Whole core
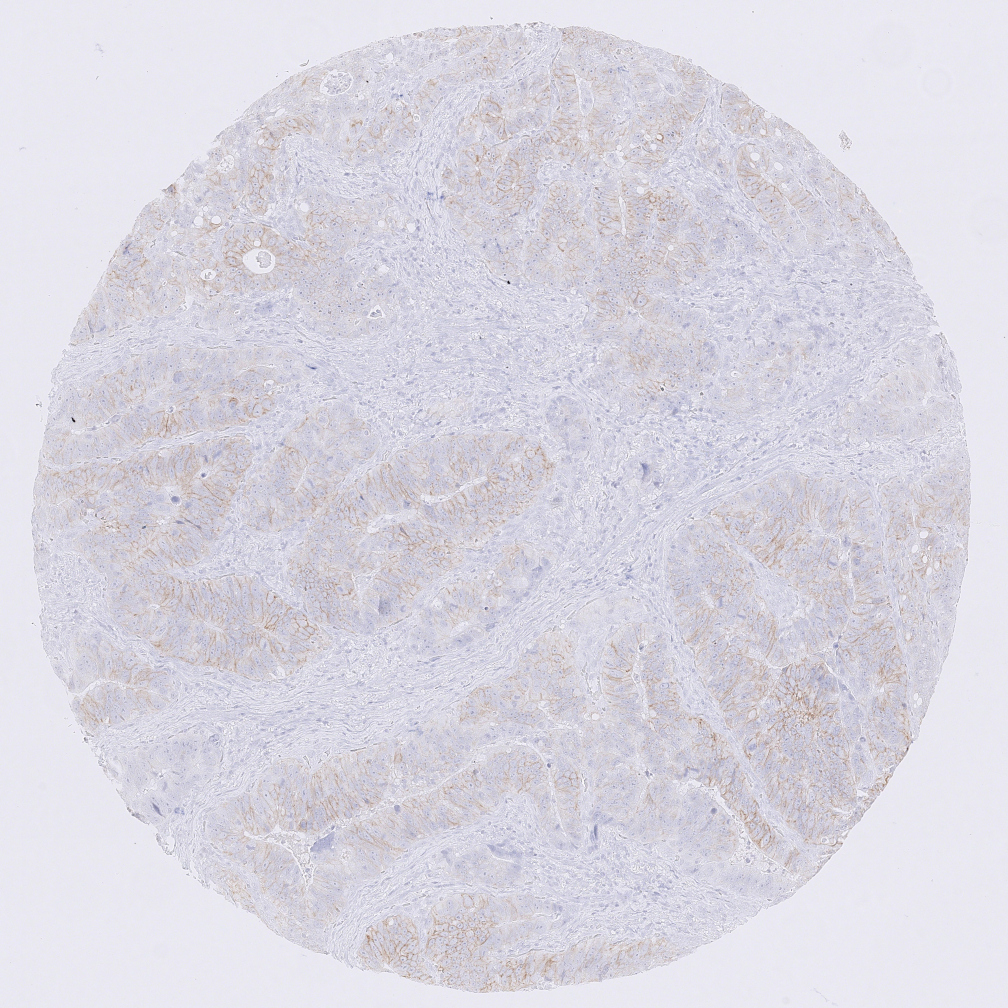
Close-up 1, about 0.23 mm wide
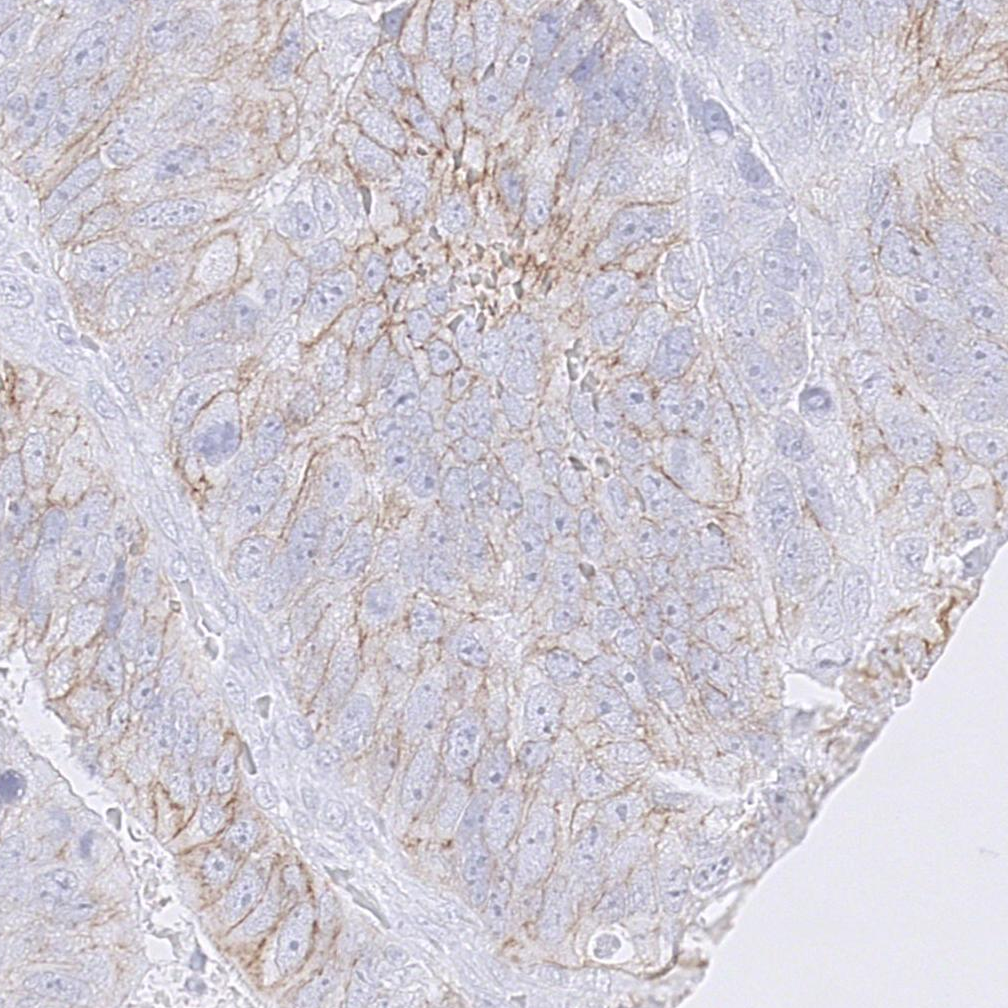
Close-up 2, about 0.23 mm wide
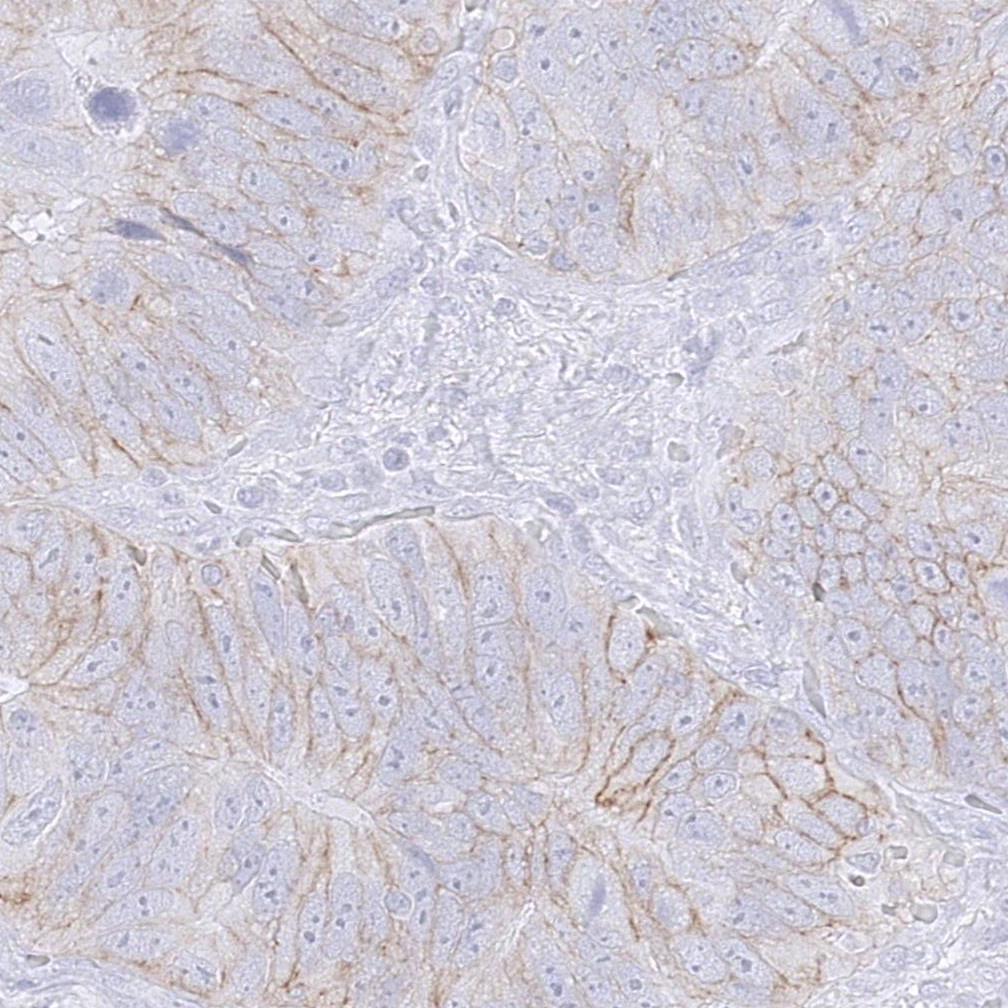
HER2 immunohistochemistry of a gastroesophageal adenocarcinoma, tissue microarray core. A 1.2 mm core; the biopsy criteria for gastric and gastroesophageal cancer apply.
Score 2+, which is equivocal.
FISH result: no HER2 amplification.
Final HER2 status: negative.